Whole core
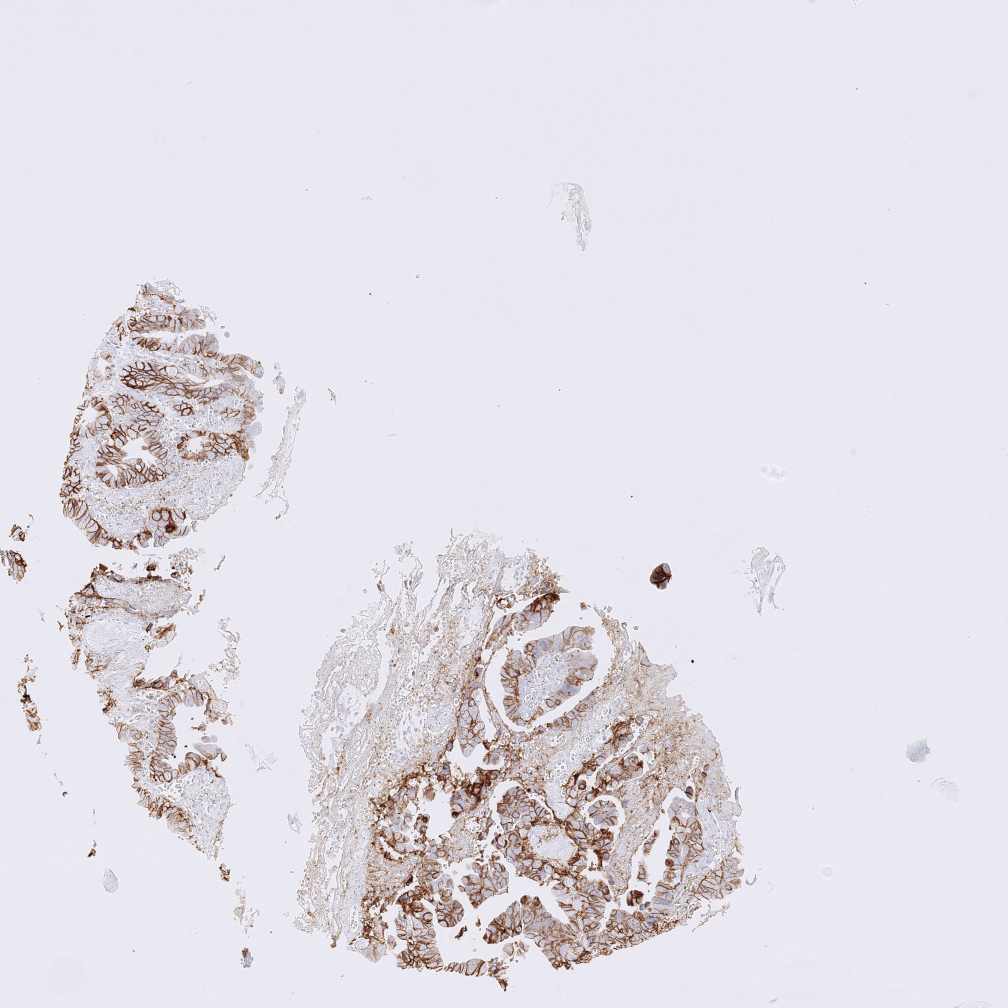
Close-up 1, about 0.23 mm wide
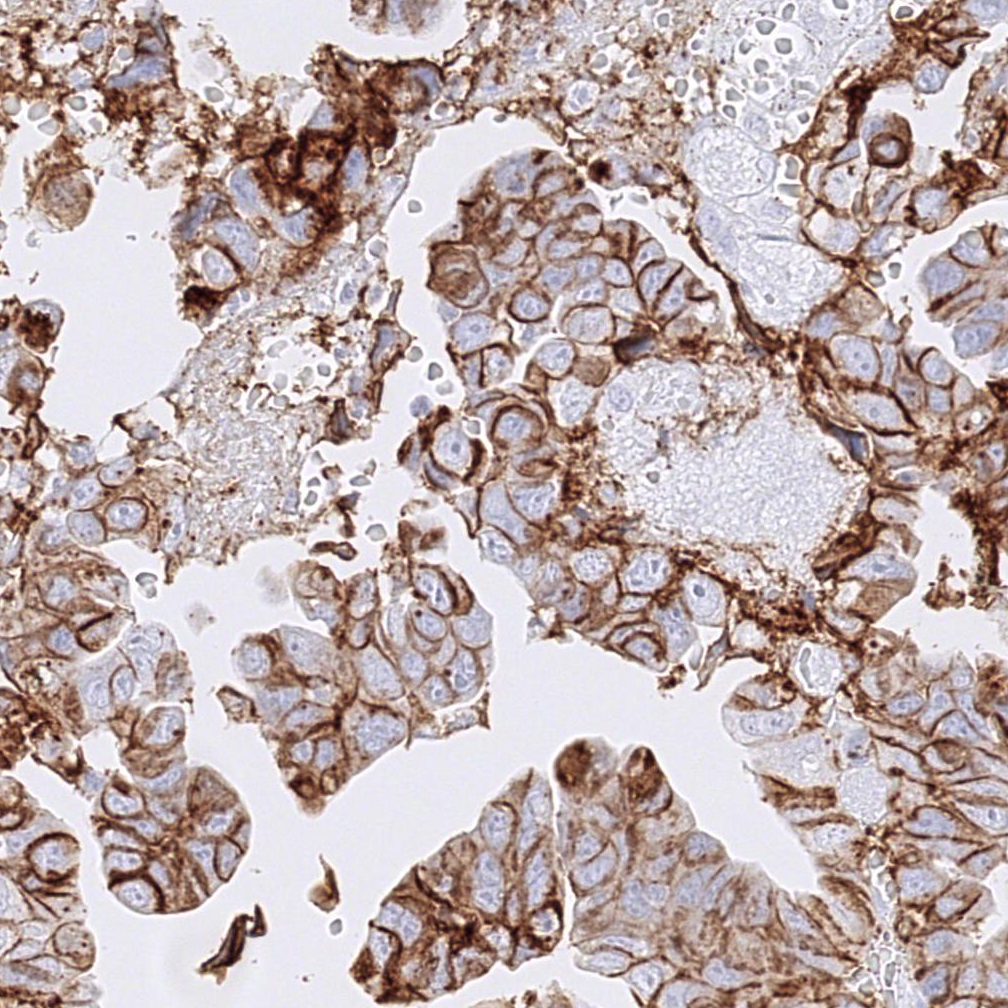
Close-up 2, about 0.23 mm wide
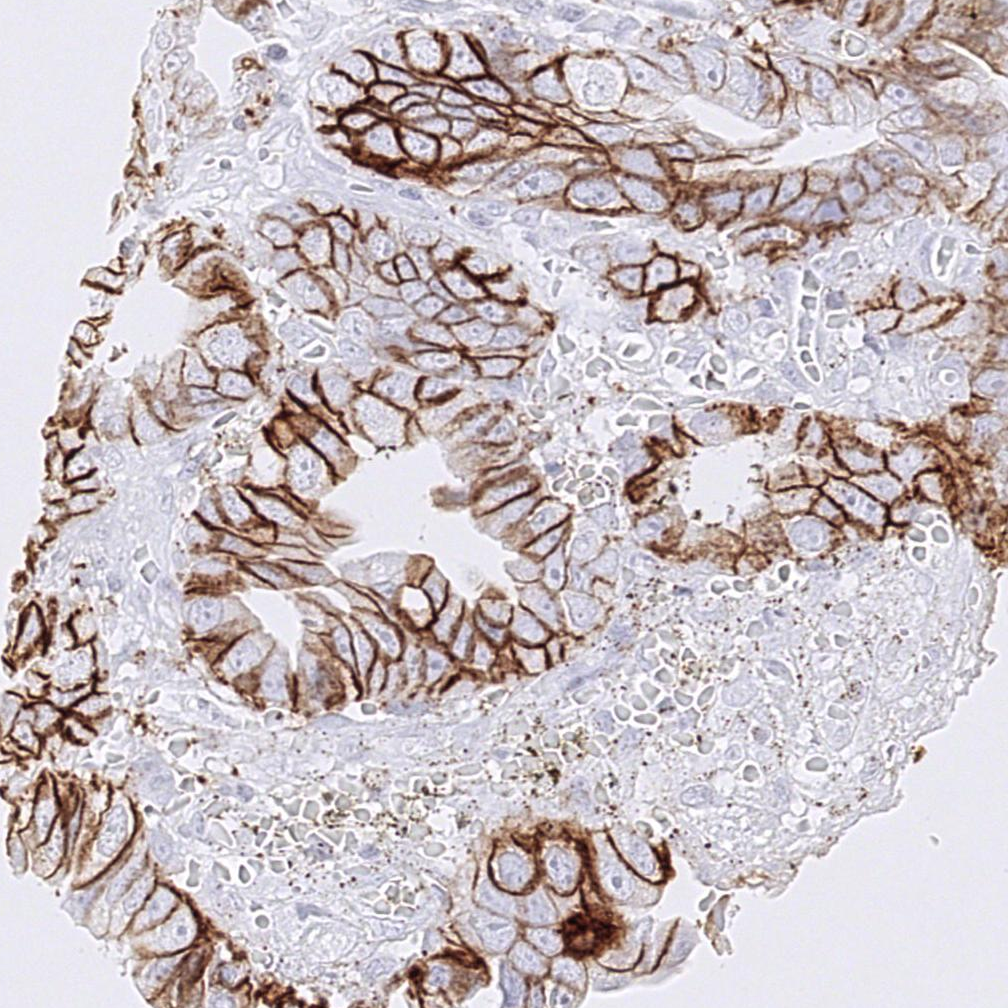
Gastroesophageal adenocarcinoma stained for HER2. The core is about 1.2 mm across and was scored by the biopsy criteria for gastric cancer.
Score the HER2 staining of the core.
IHC score 3+, positive.